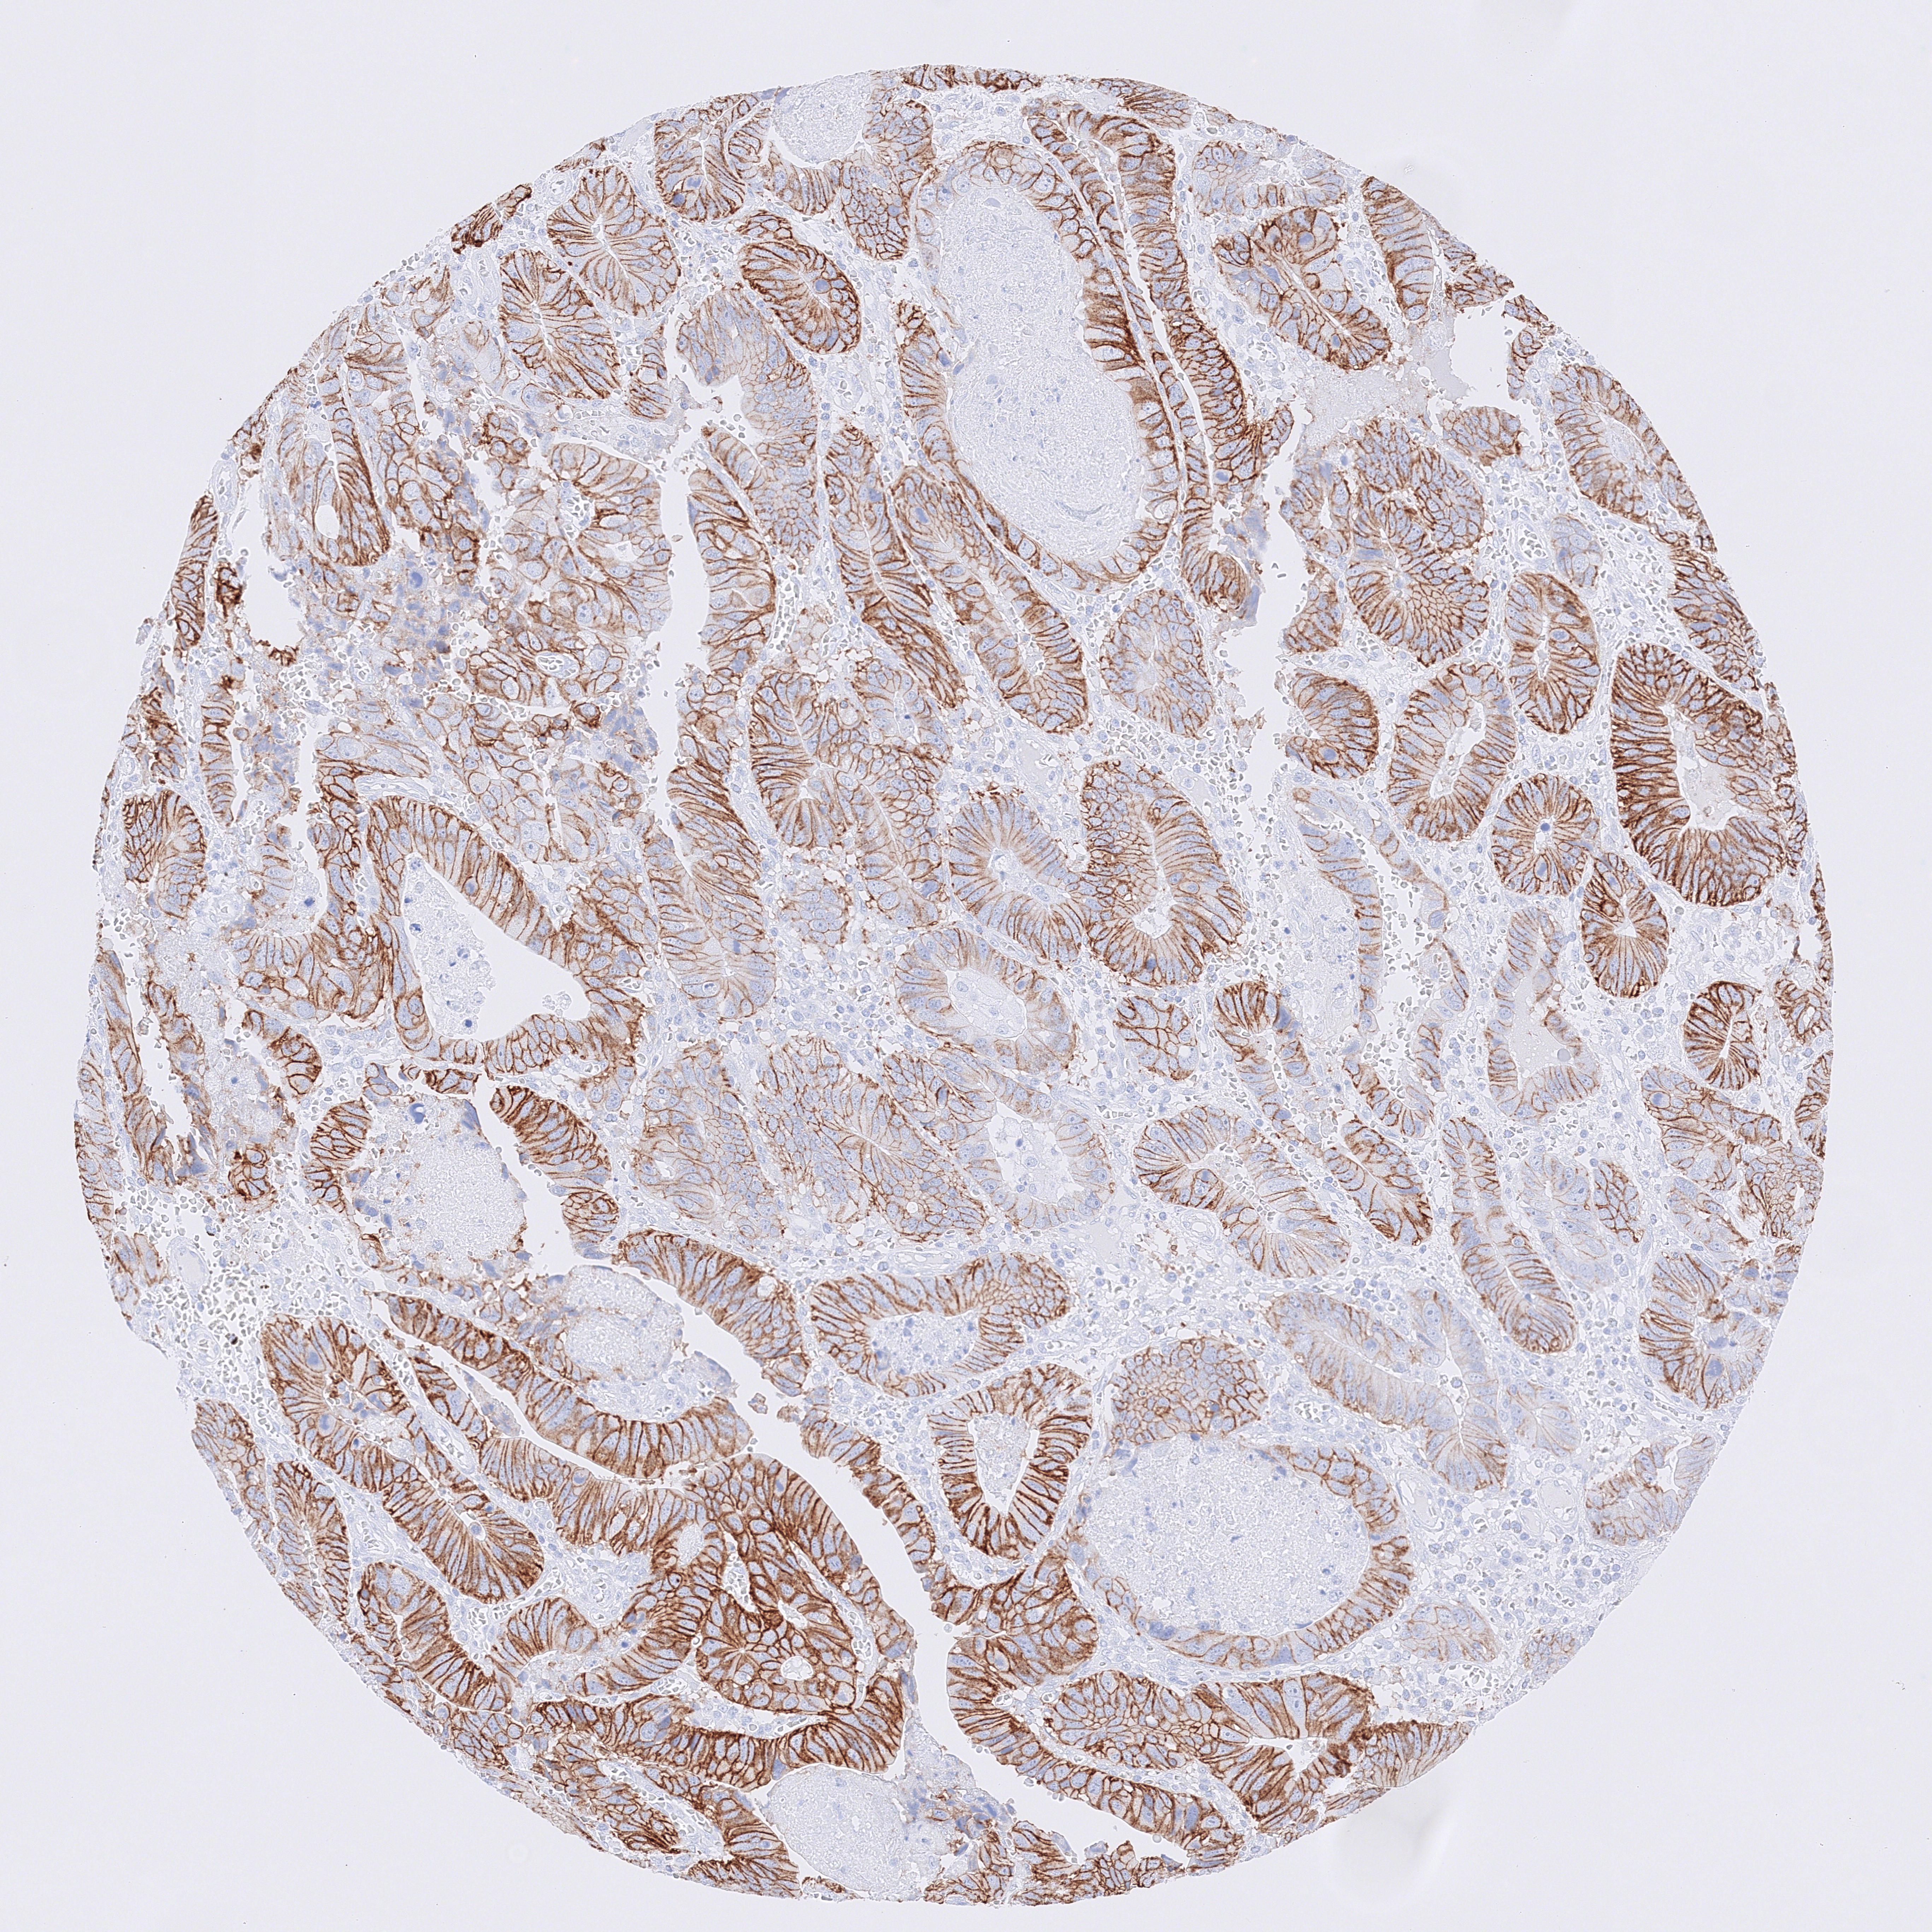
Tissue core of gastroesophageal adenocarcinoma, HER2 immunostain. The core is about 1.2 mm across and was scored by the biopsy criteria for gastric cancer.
IHC score: 3+ (positive).